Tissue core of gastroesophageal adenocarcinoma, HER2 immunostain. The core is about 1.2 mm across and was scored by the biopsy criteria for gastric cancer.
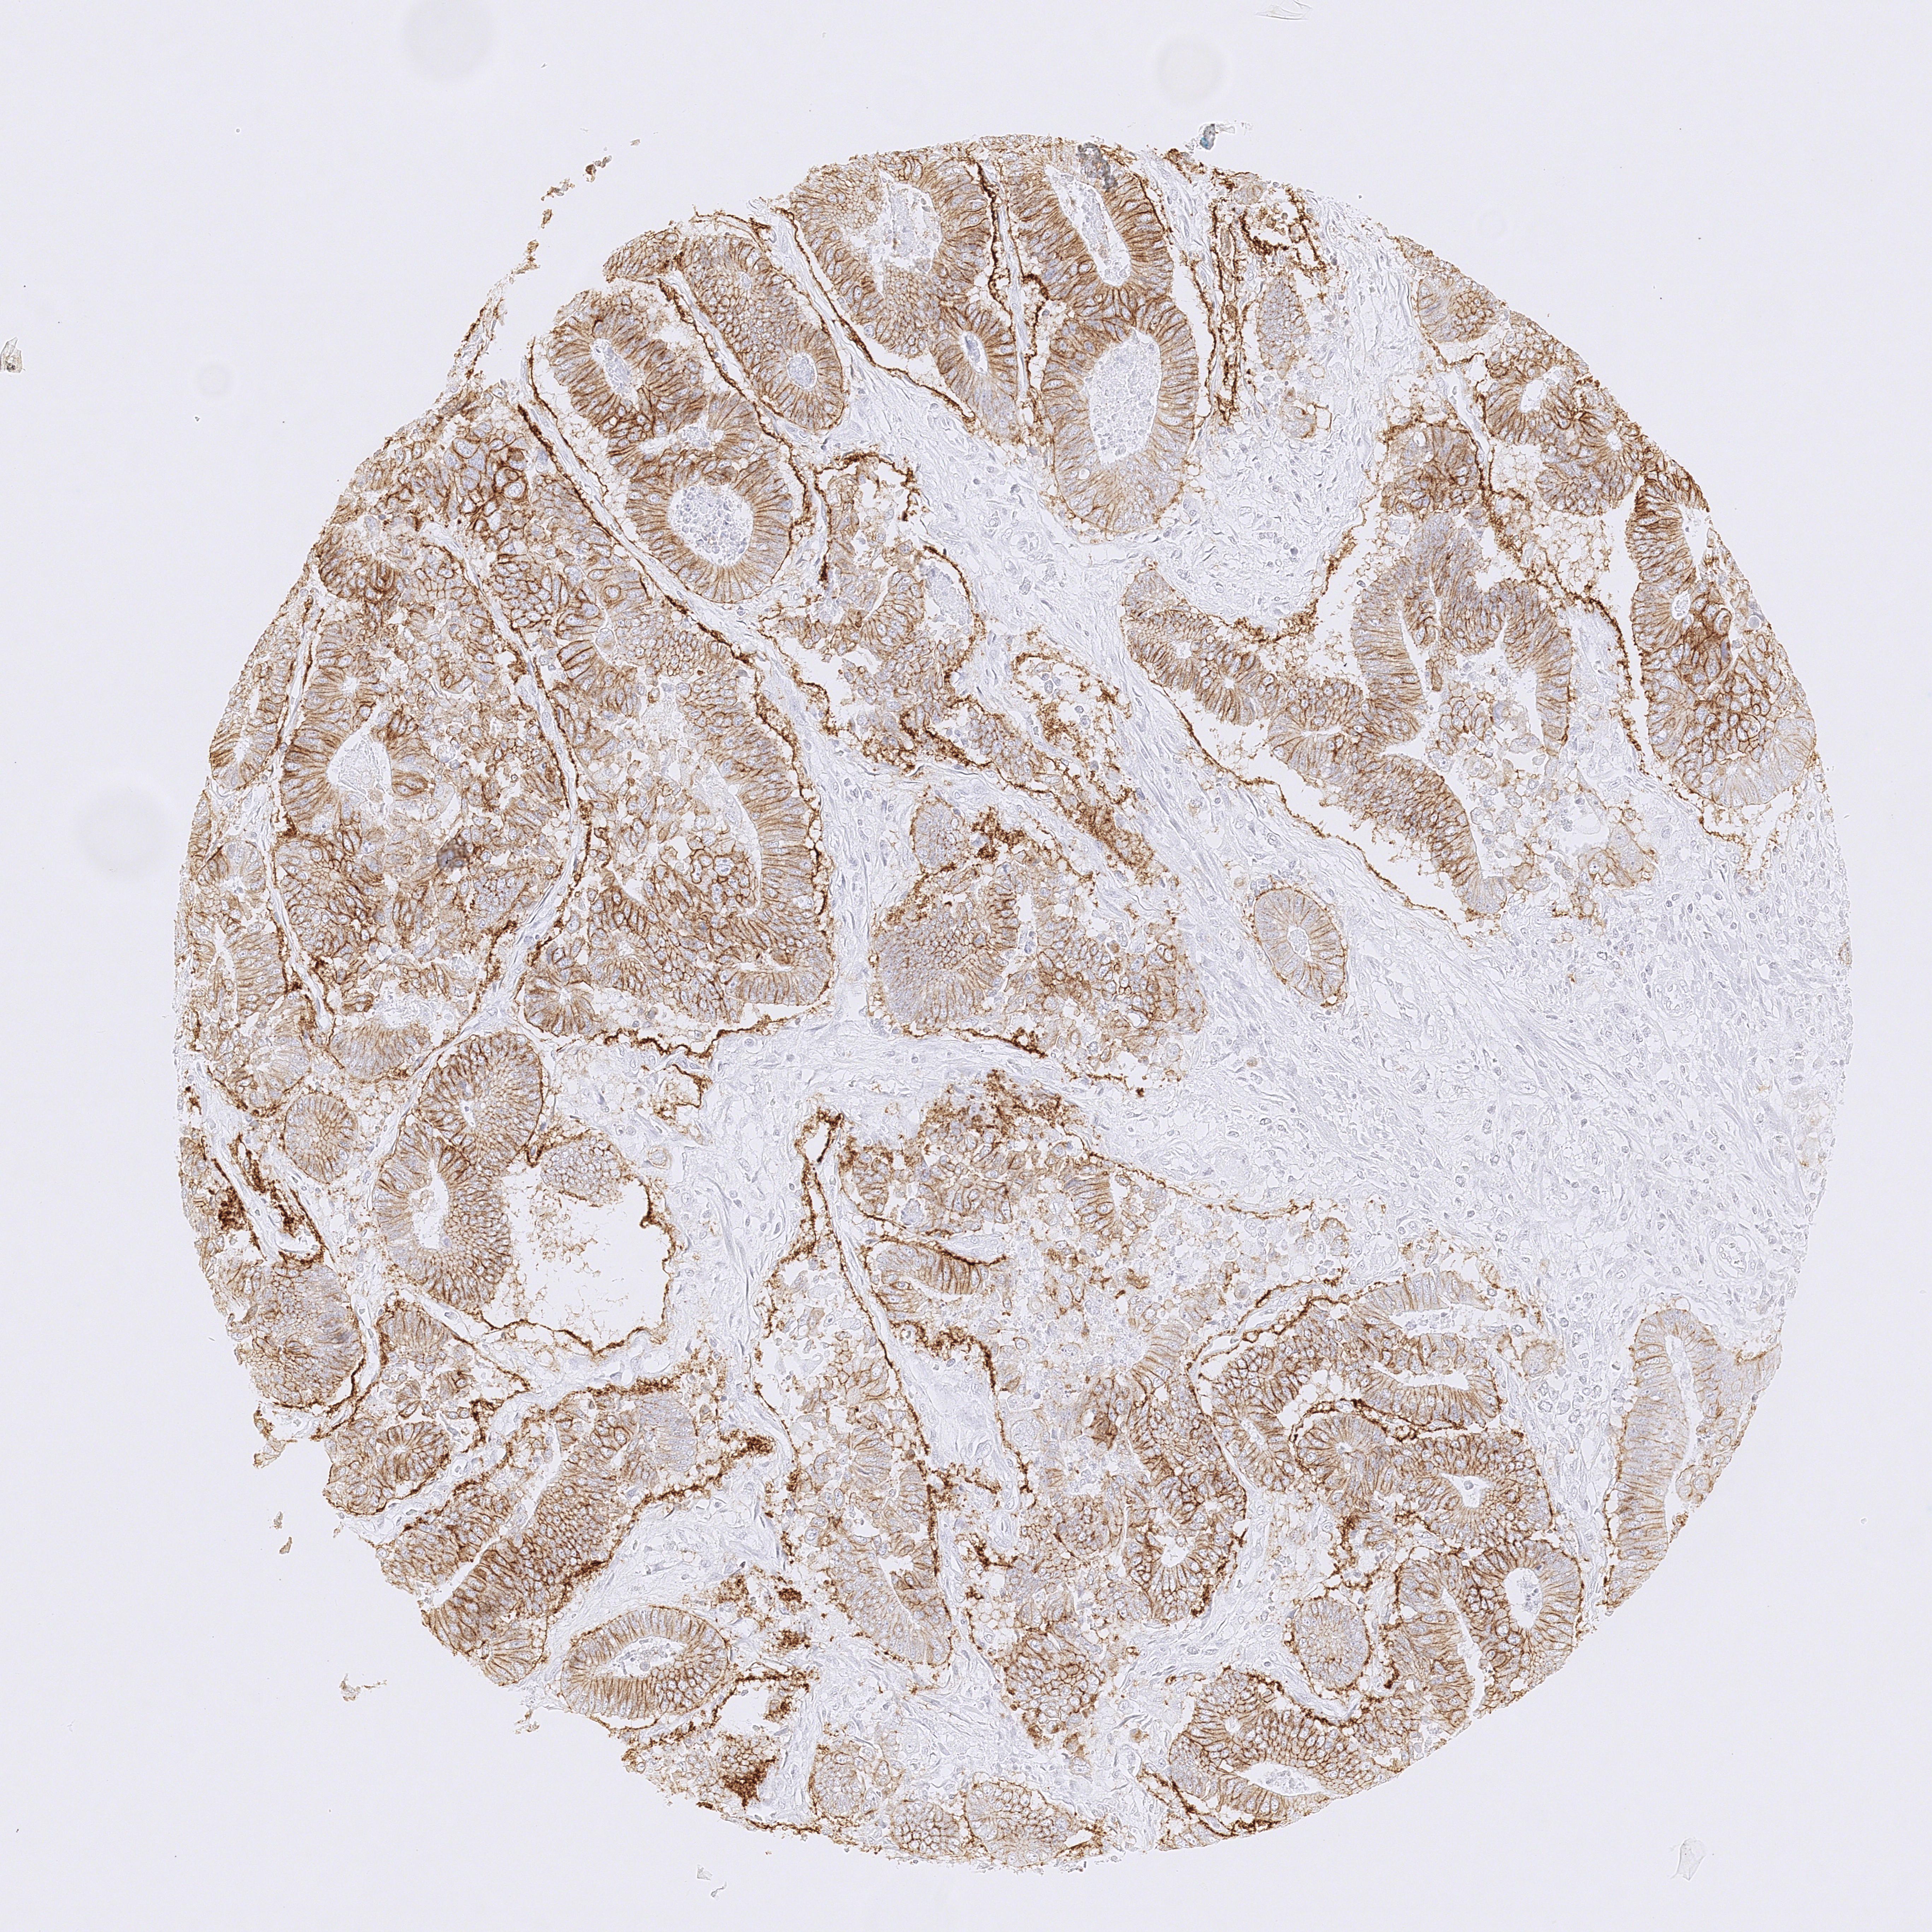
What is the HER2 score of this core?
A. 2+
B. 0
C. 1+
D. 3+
D. 3+